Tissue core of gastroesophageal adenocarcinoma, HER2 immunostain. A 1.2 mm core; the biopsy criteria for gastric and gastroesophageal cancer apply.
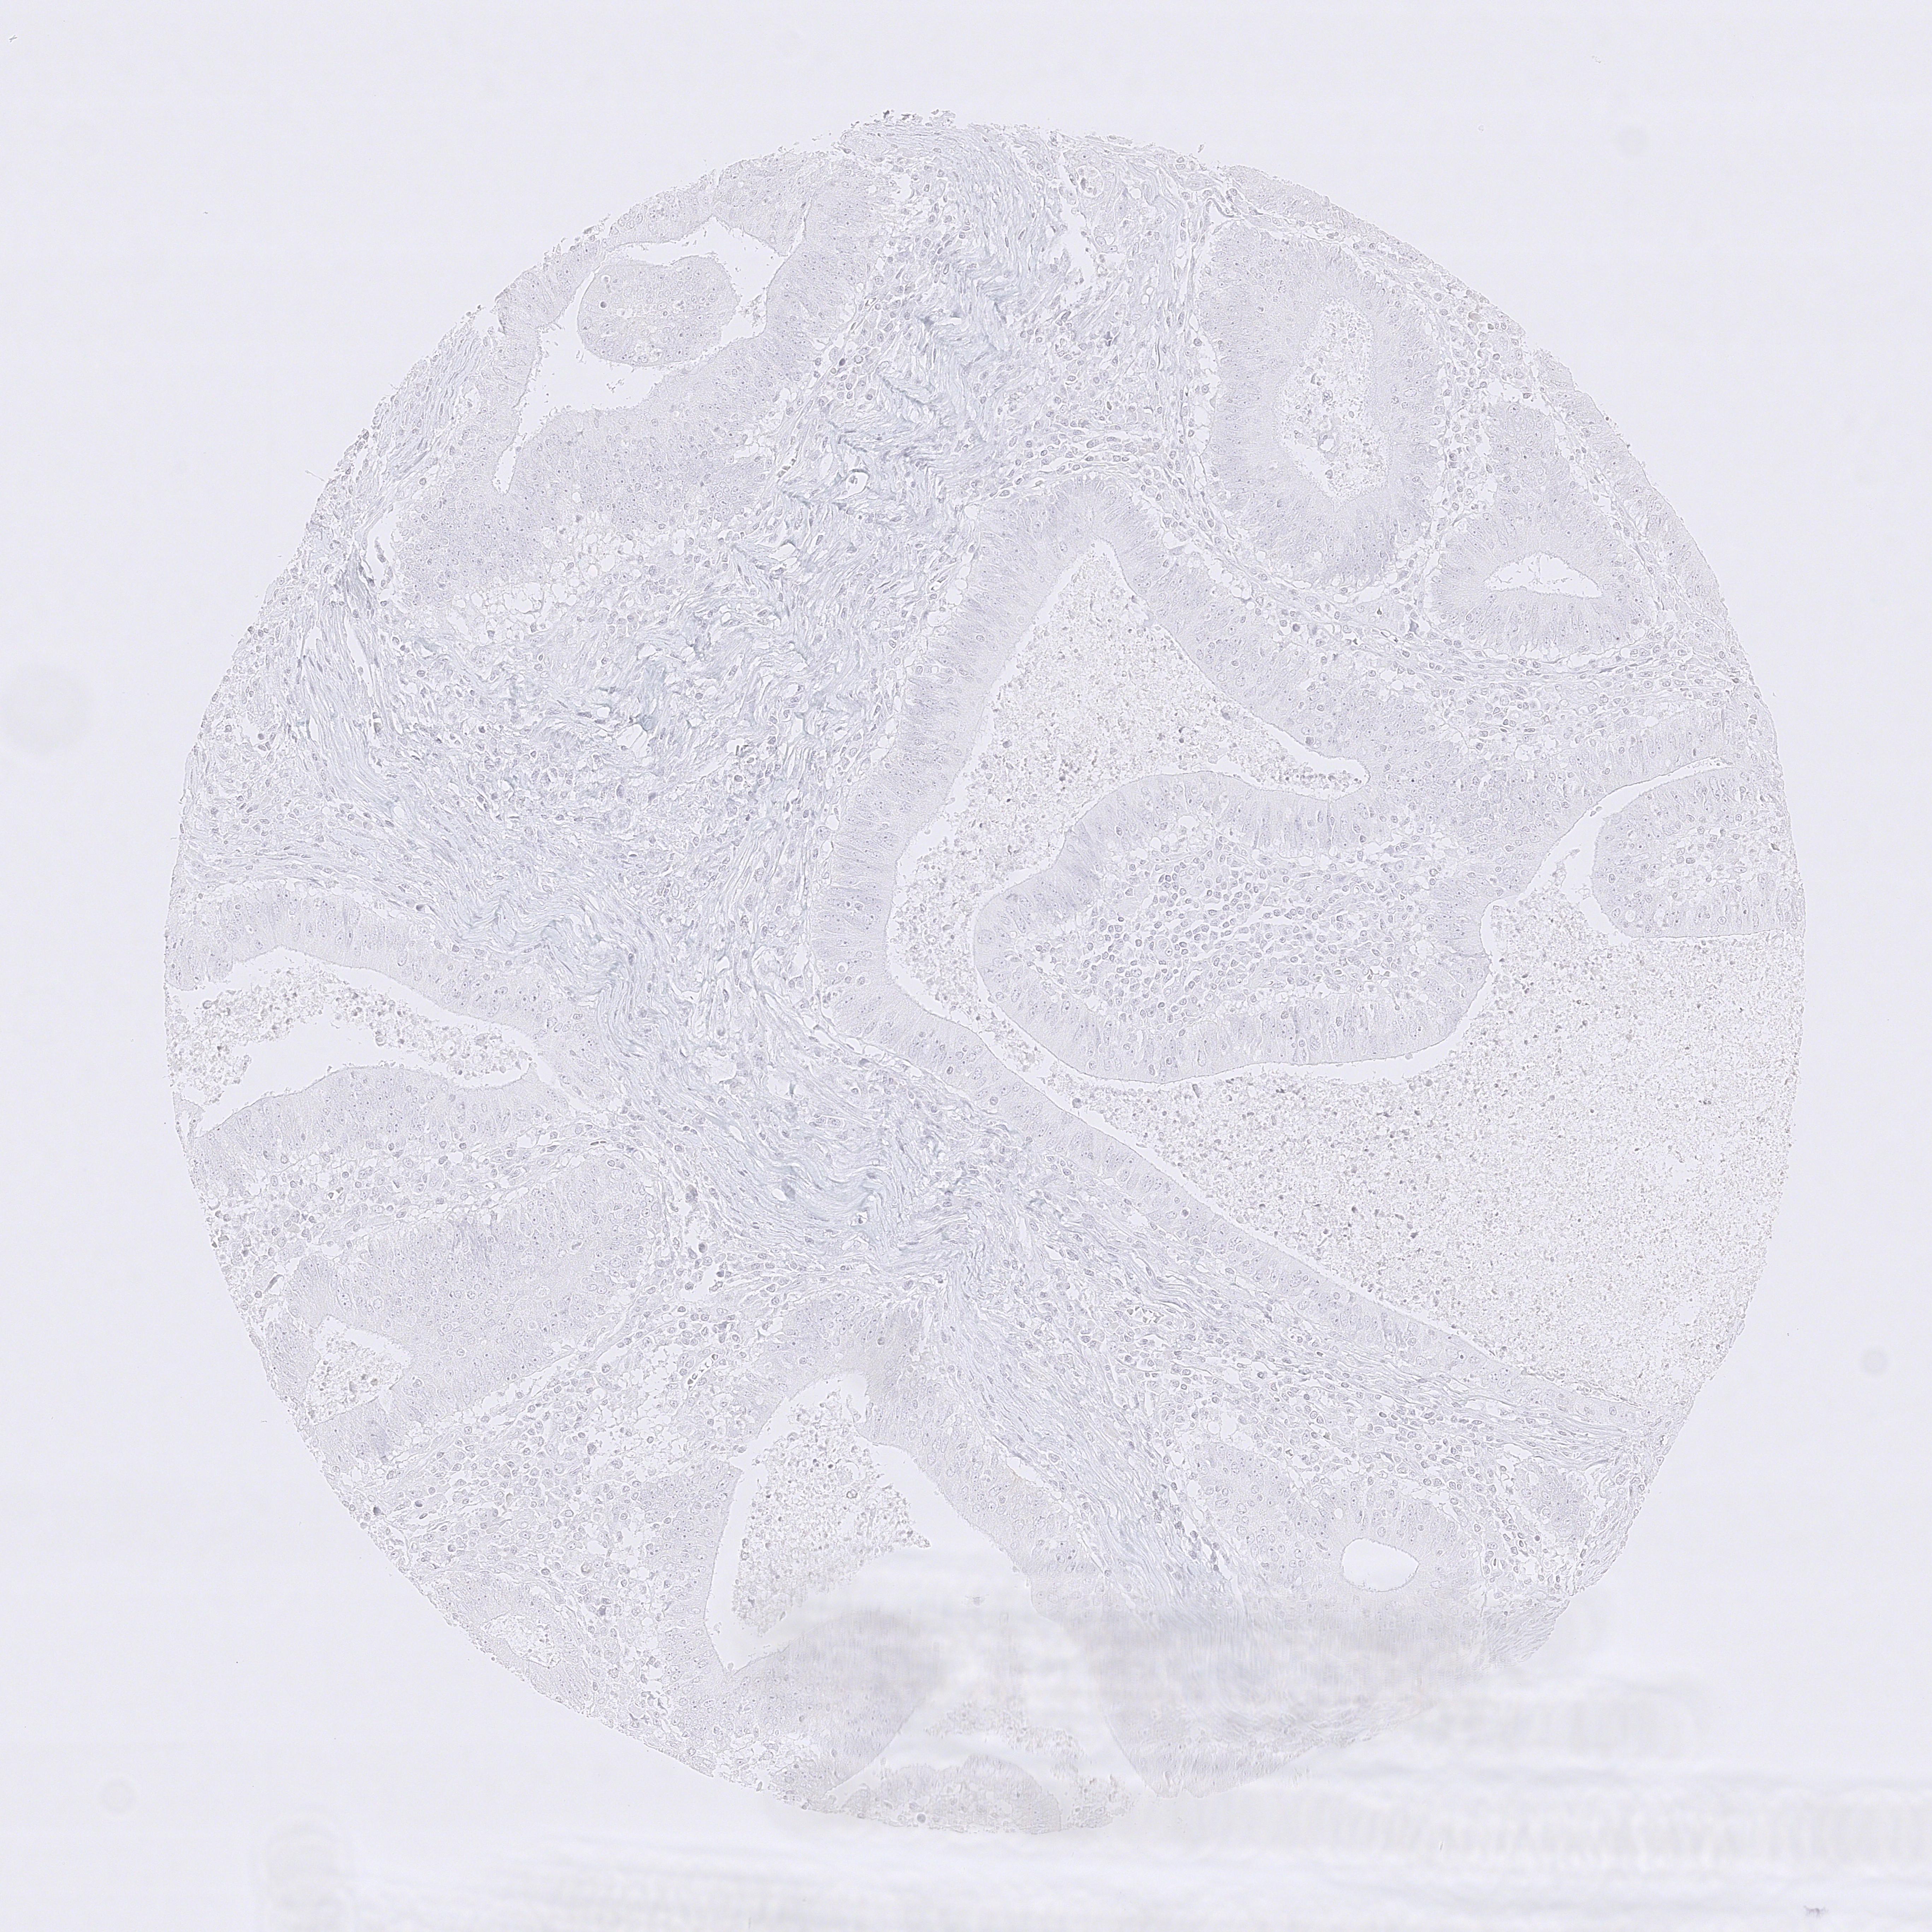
HER2 IHC score: 0 (negative).